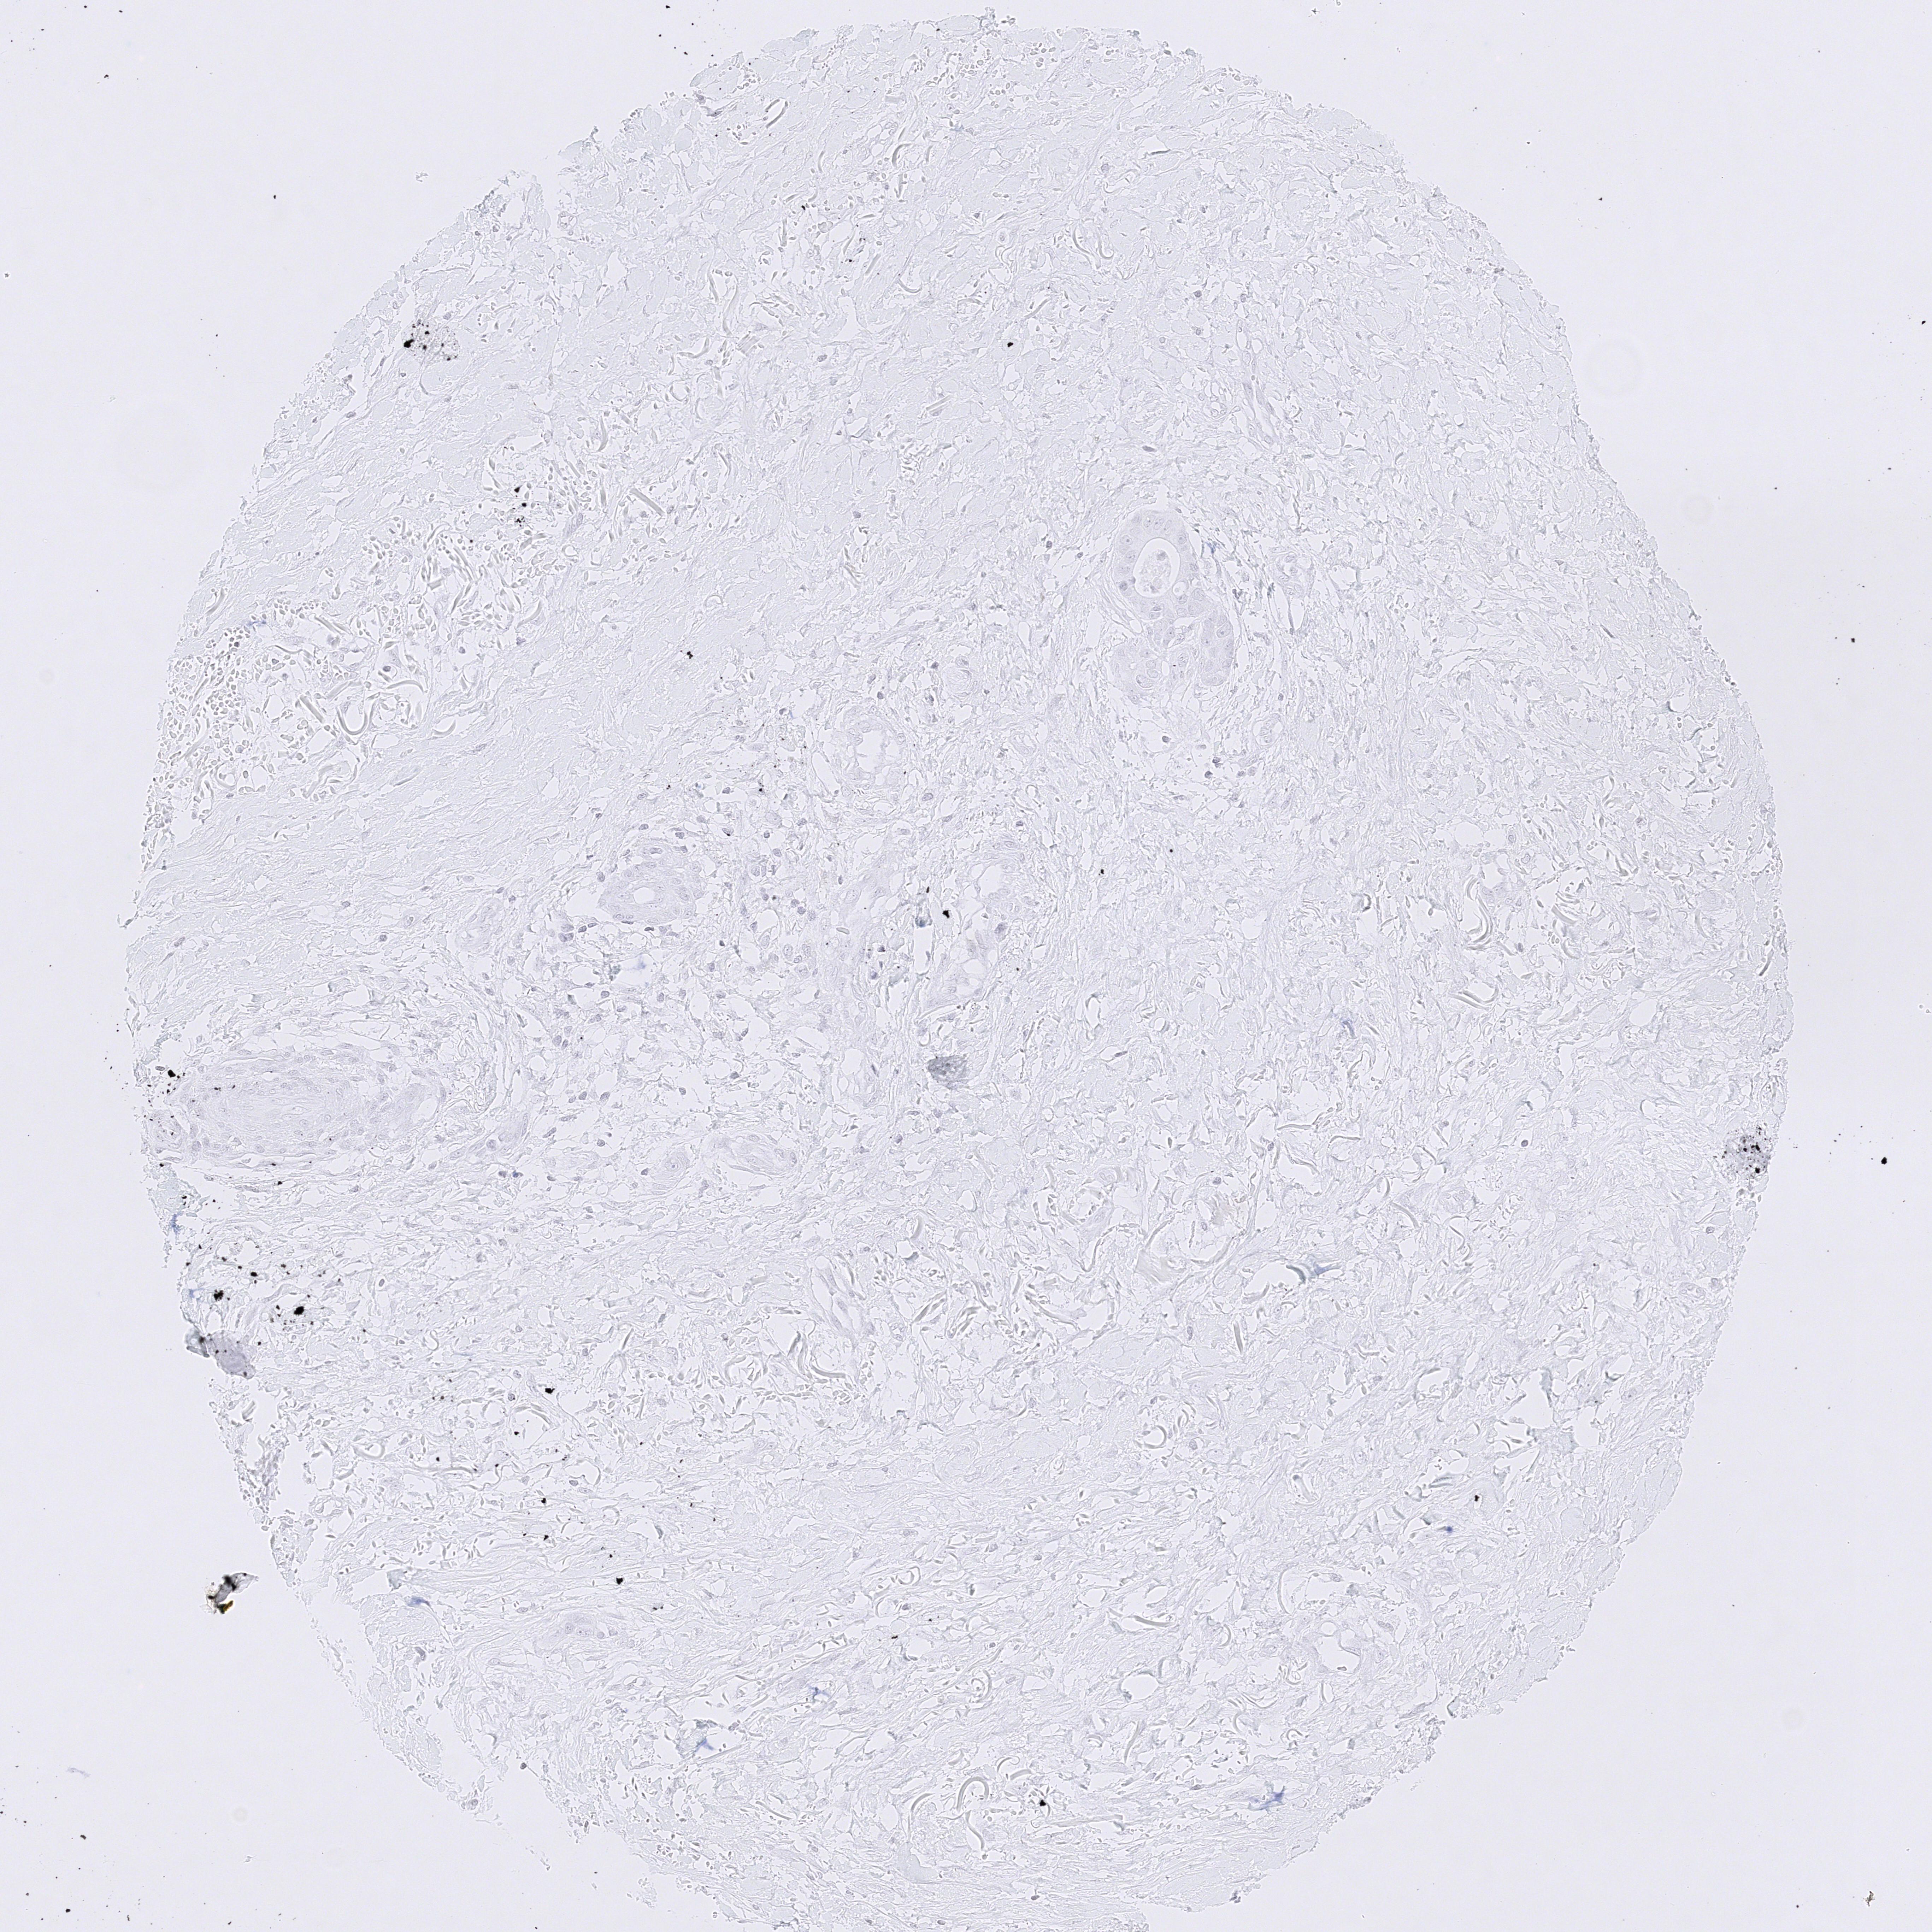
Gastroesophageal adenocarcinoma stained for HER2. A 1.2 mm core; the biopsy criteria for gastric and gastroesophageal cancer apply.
{"her2_score": "0", "interpretation": "negative"}